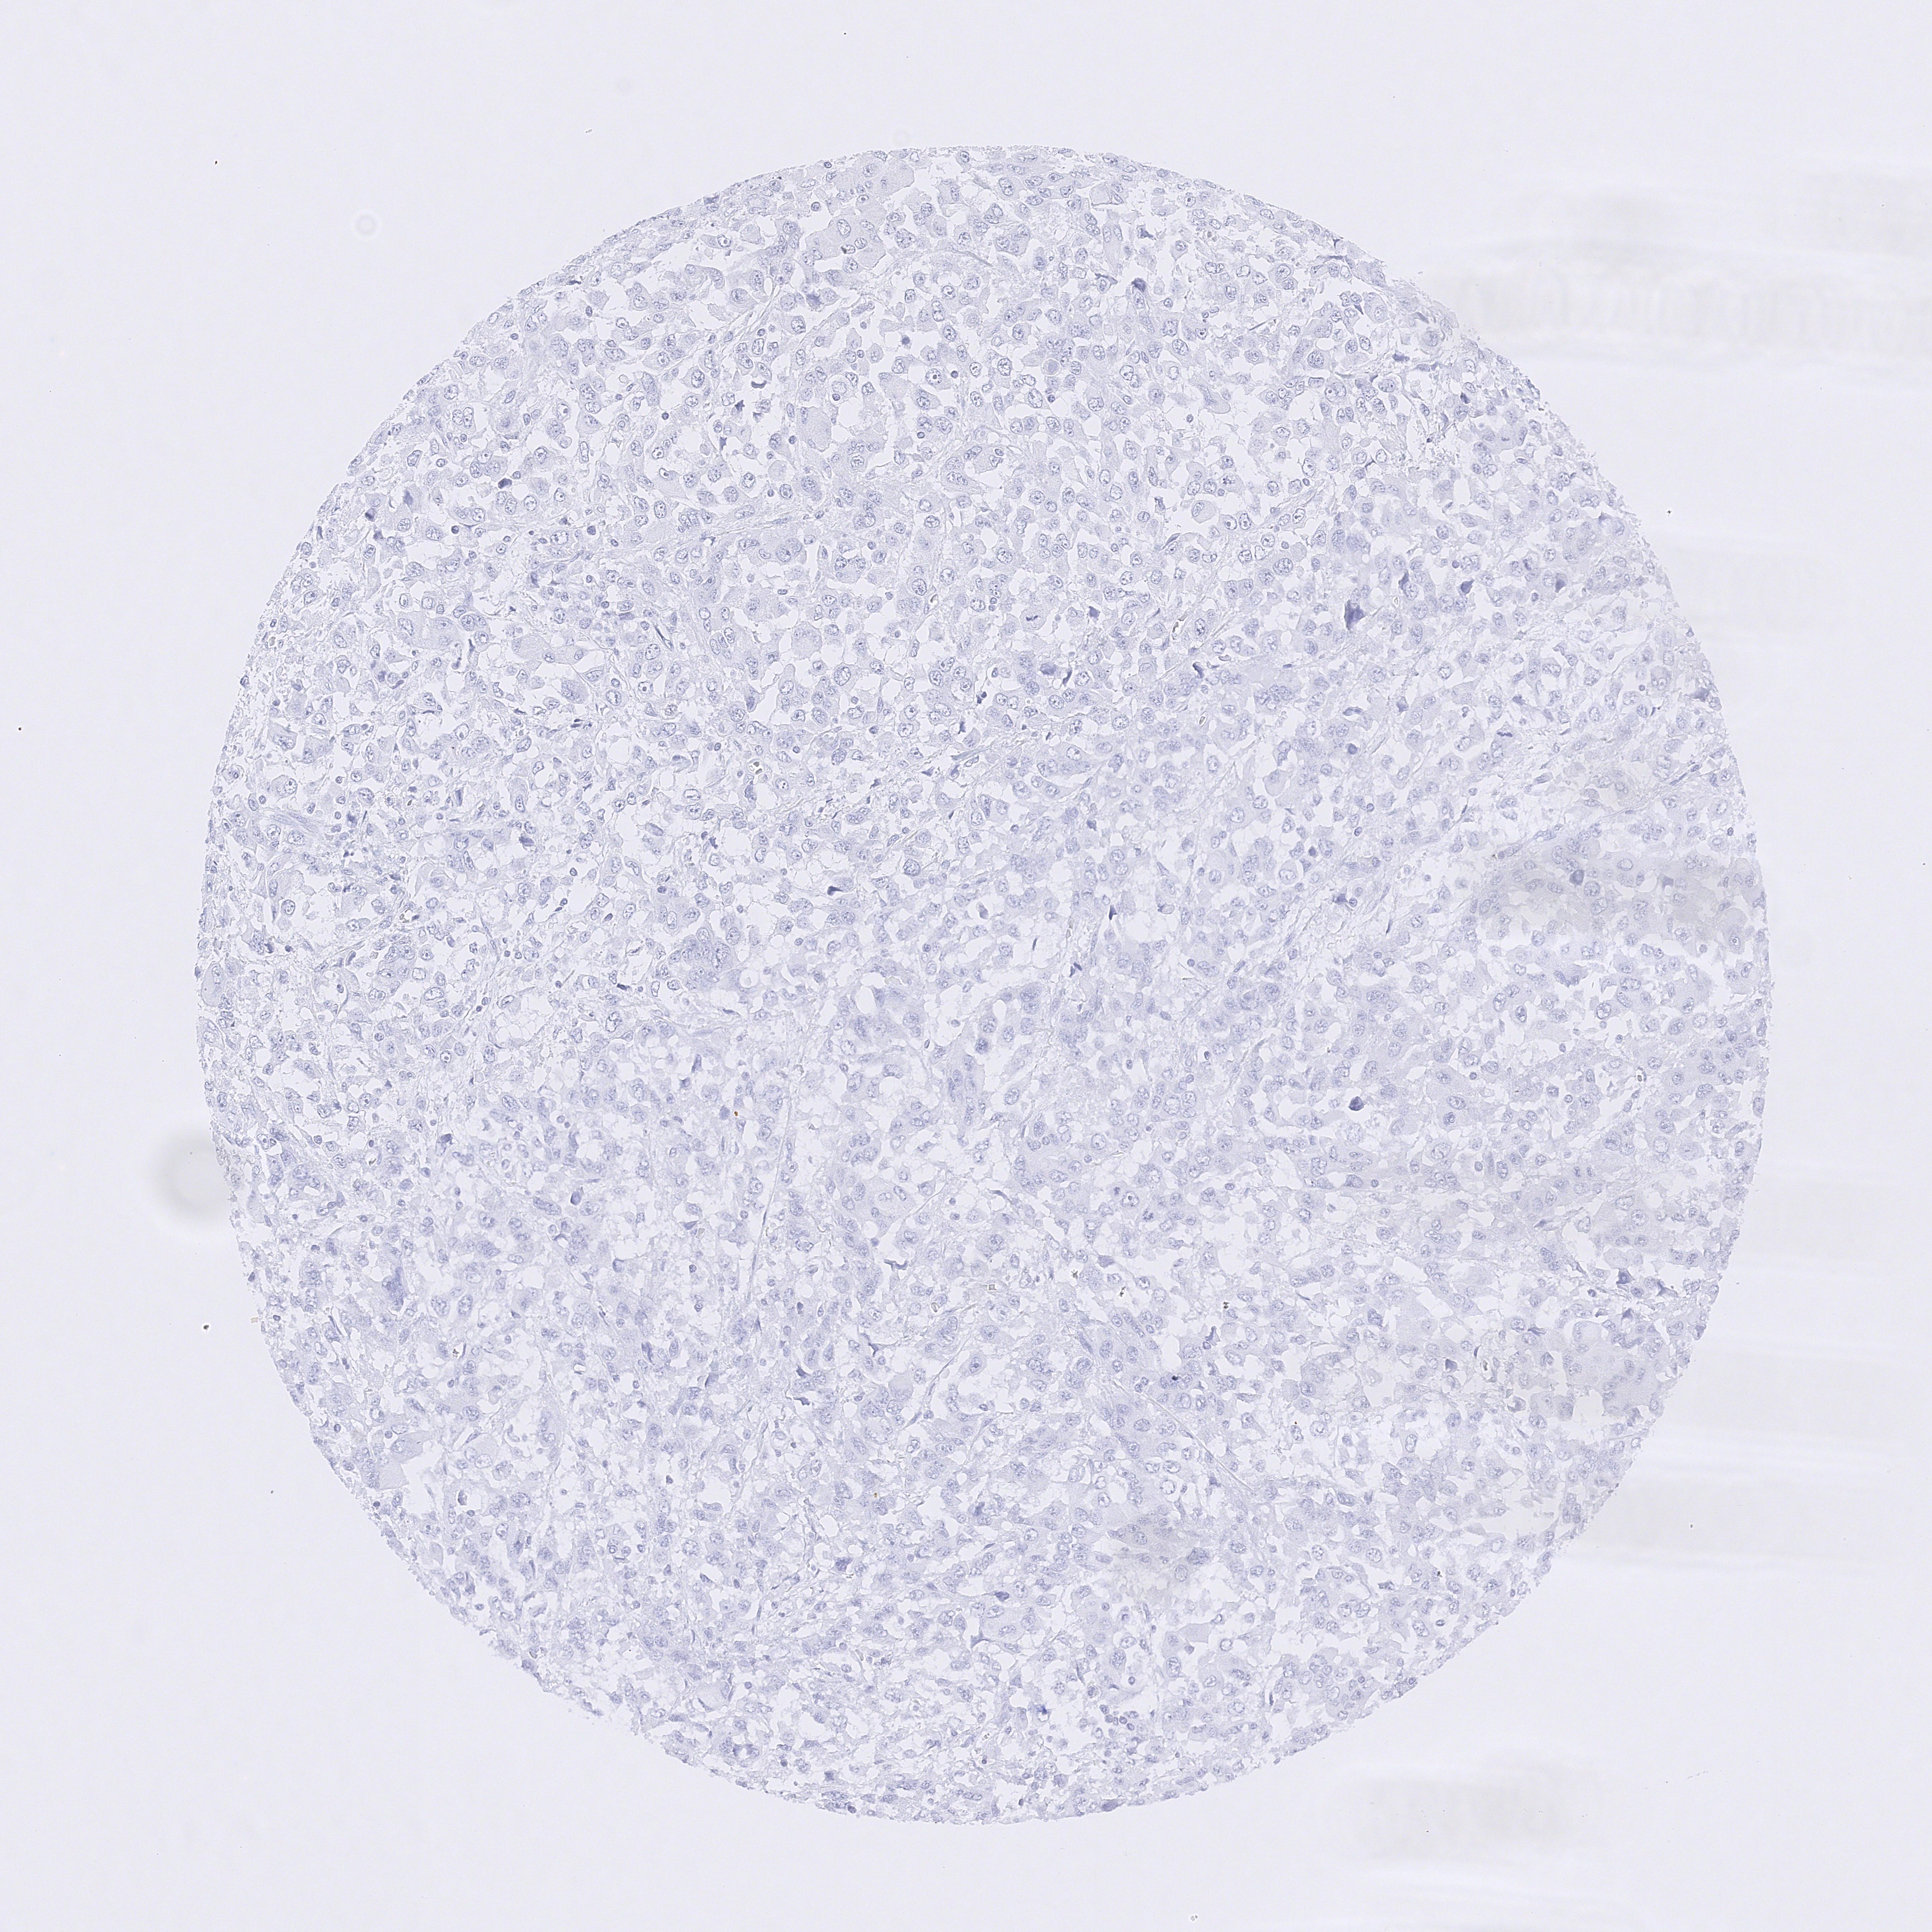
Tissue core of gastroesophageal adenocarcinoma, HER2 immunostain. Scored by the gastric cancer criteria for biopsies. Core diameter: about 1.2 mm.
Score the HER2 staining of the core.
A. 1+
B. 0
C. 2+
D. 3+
B. 0